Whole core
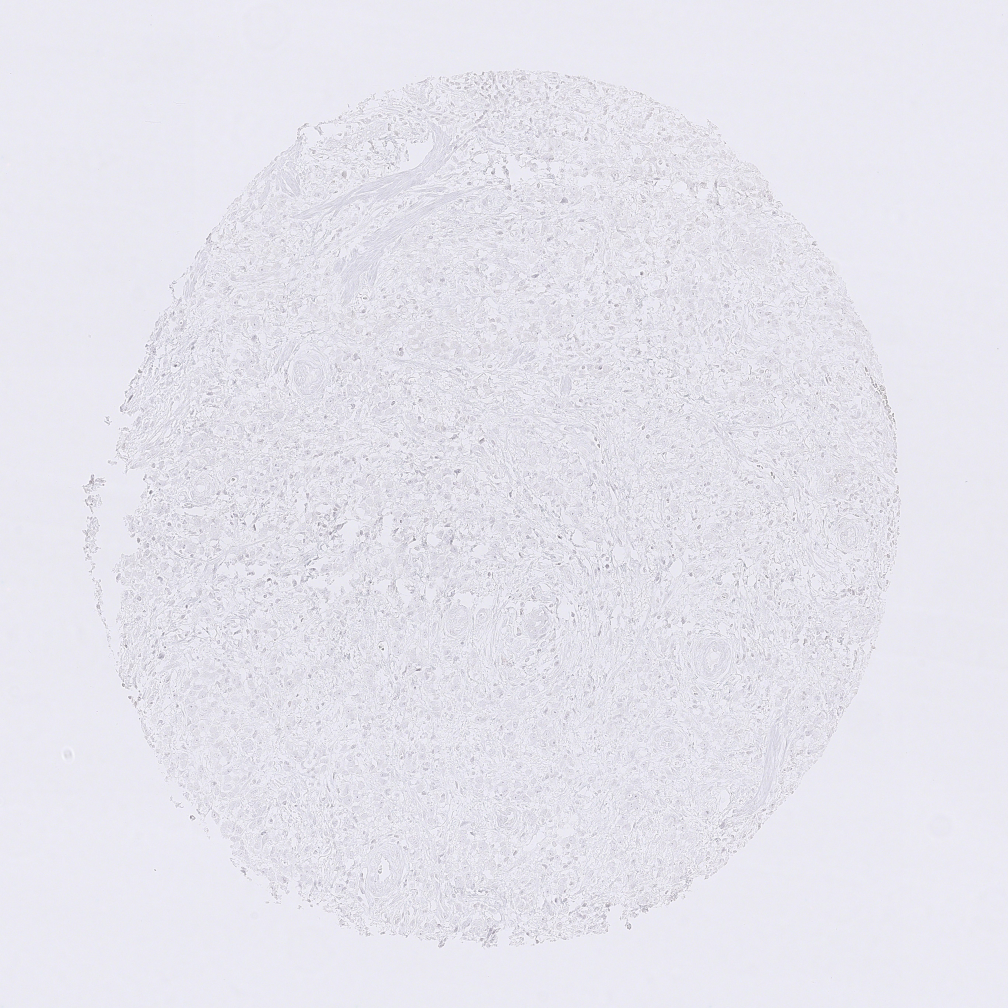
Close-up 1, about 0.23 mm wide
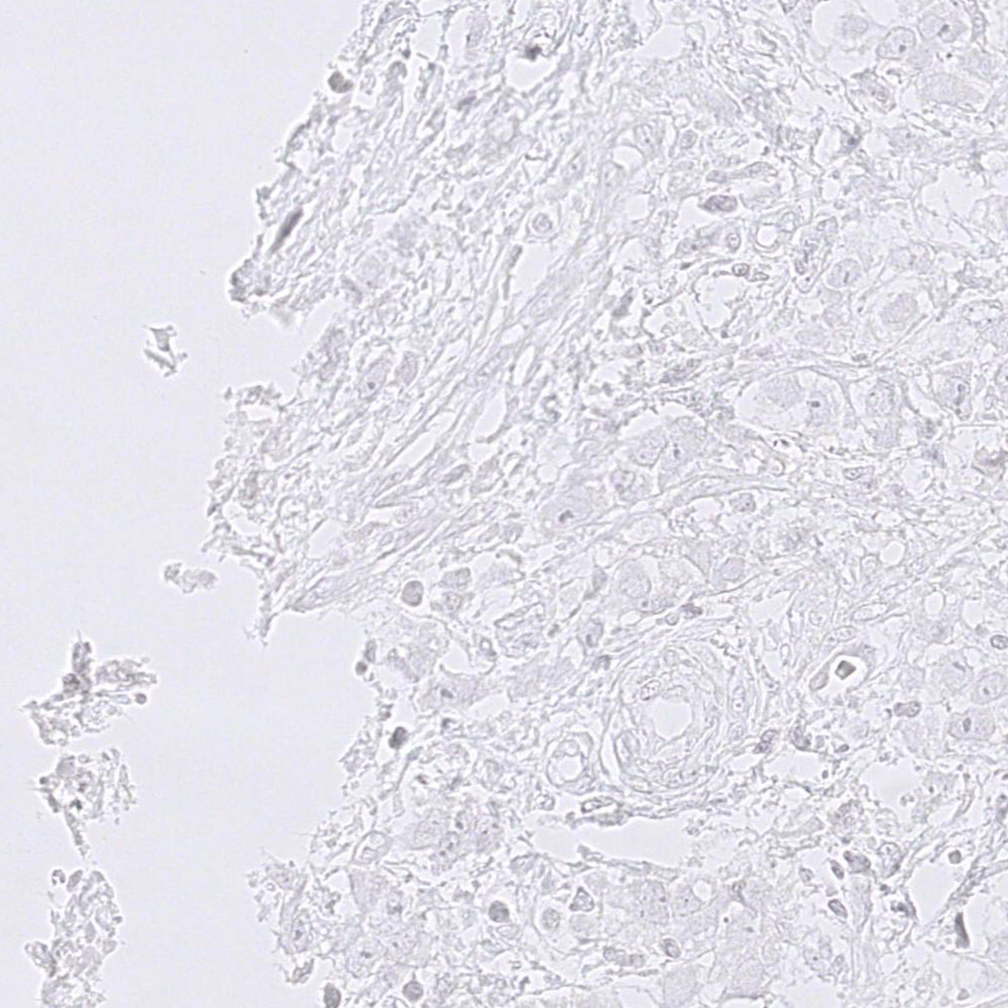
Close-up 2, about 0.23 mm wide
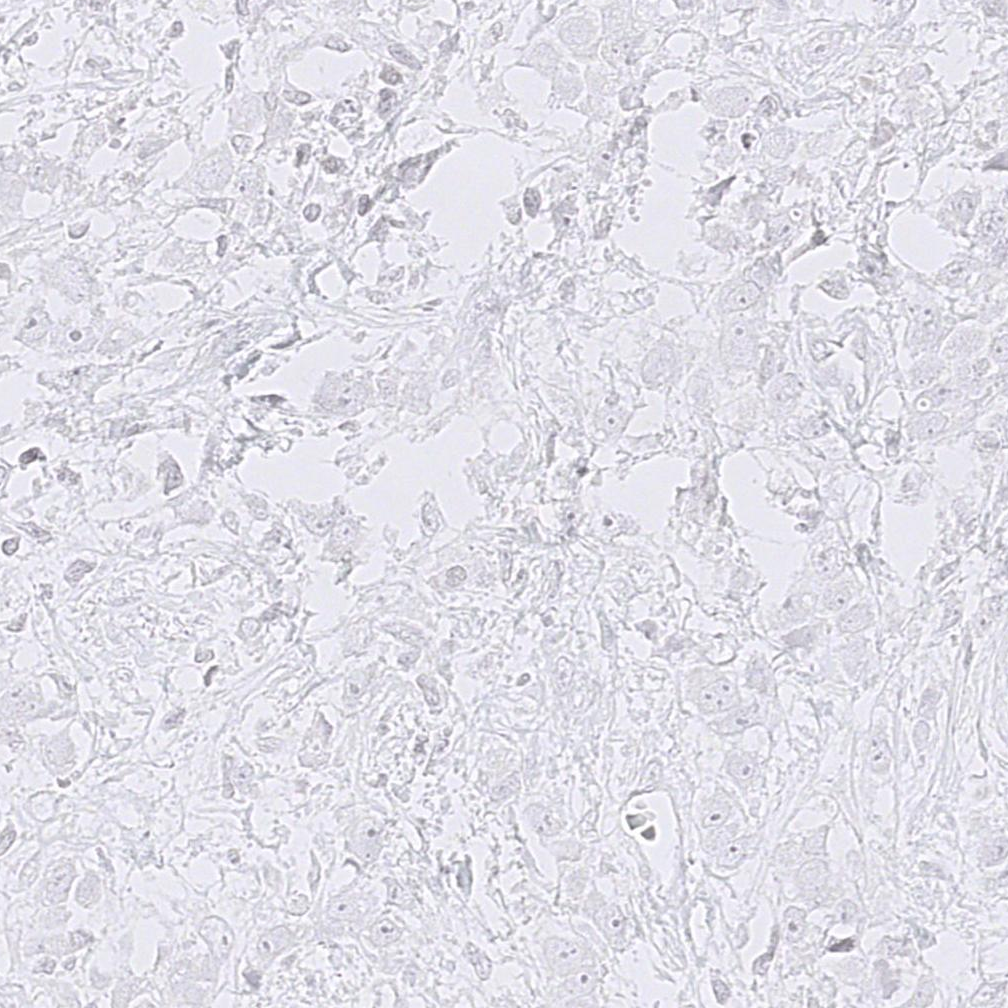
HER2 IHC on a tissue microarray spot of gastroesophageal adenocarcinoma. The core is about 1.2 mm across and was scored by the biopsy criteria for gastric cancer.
Negative for HER2 by immunohistochemistry (score 0).